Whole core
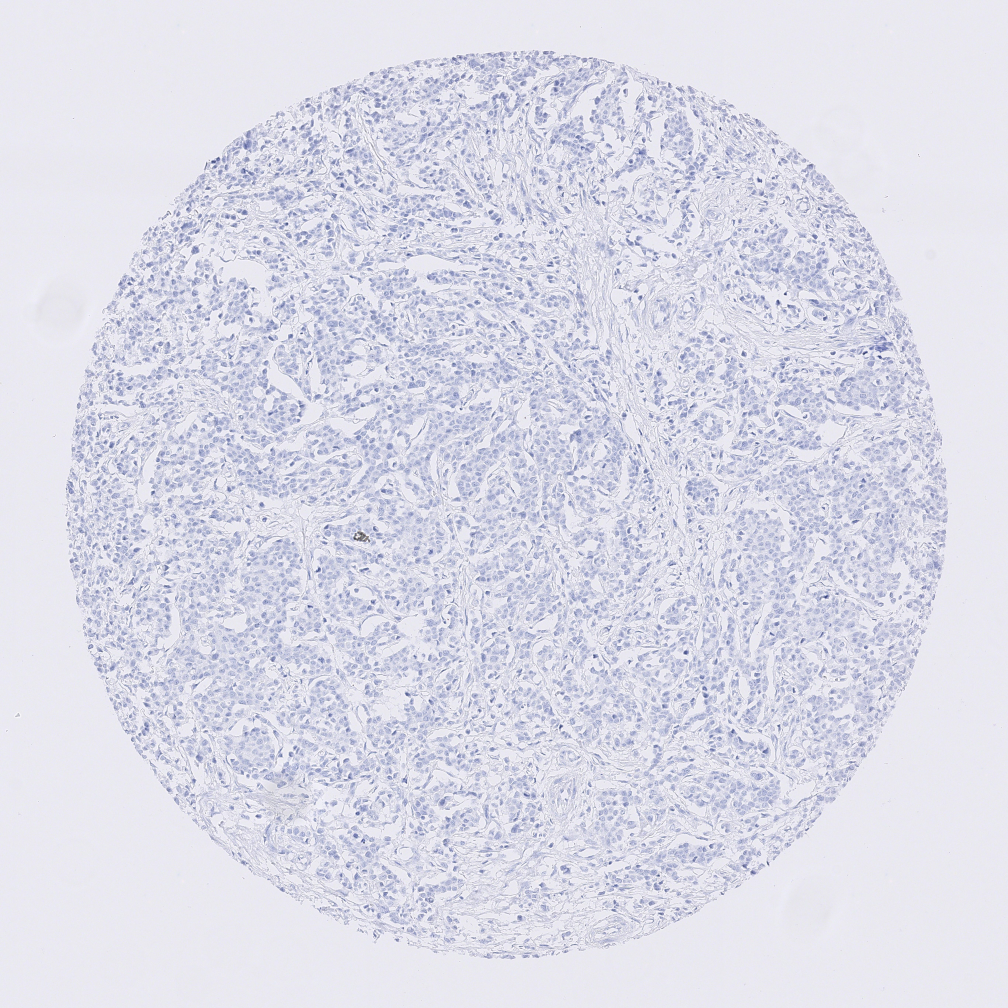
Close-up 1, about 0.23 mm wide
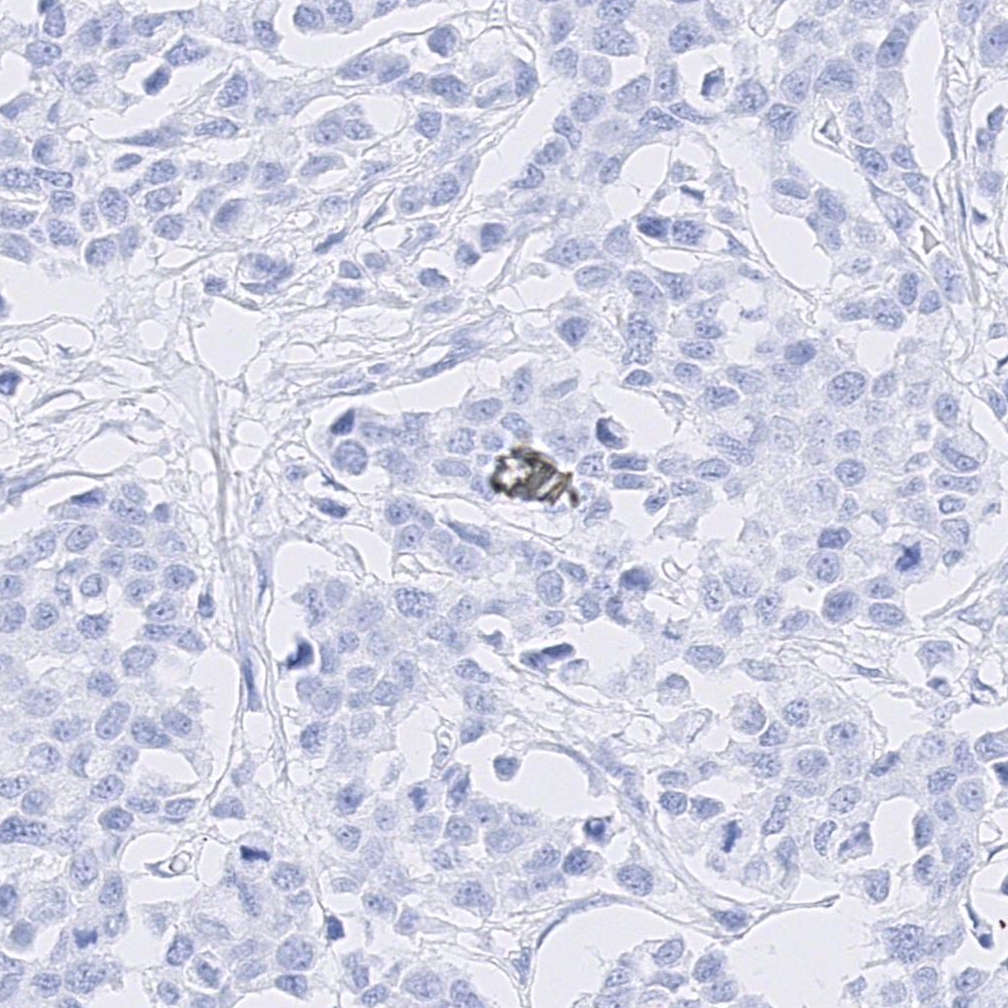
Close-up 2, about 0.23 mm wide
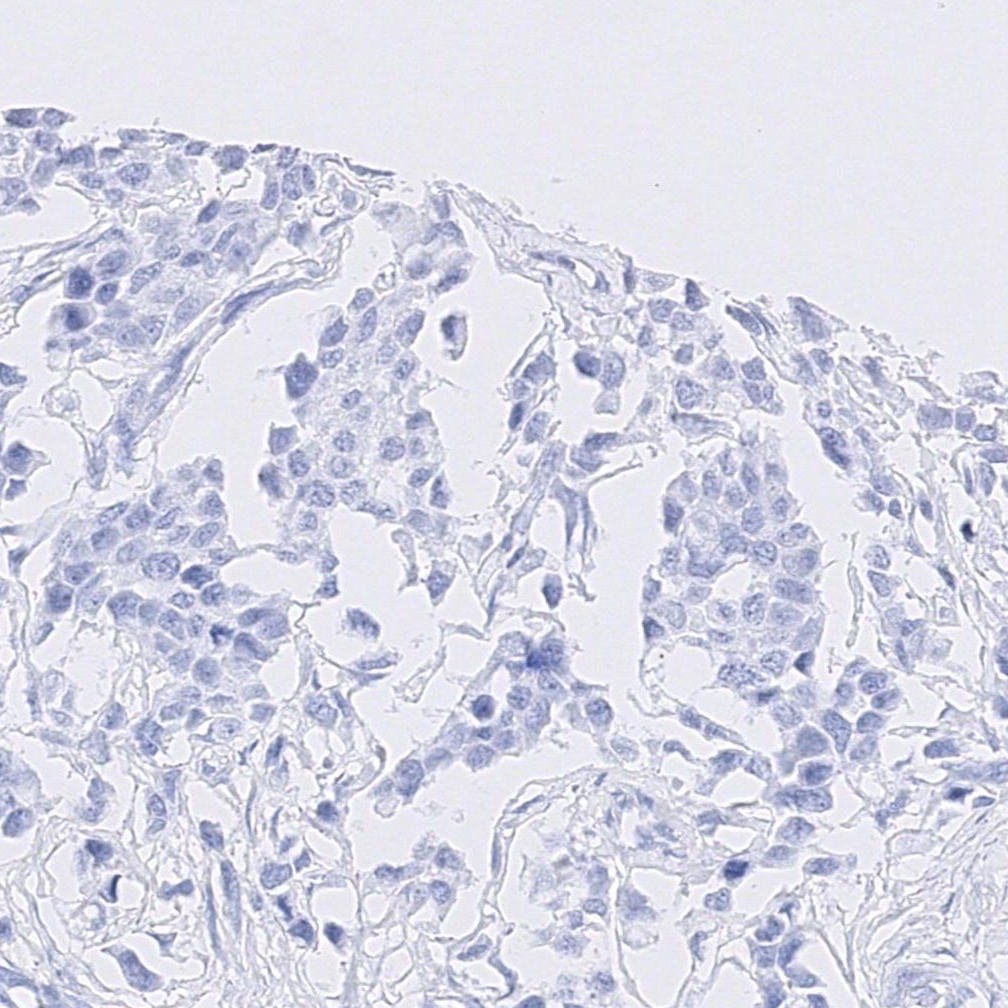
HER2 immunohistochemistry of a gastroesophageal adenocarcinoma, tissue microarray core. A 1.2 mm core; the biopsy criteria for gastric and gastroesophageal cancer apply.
HER2 score 0, negative.